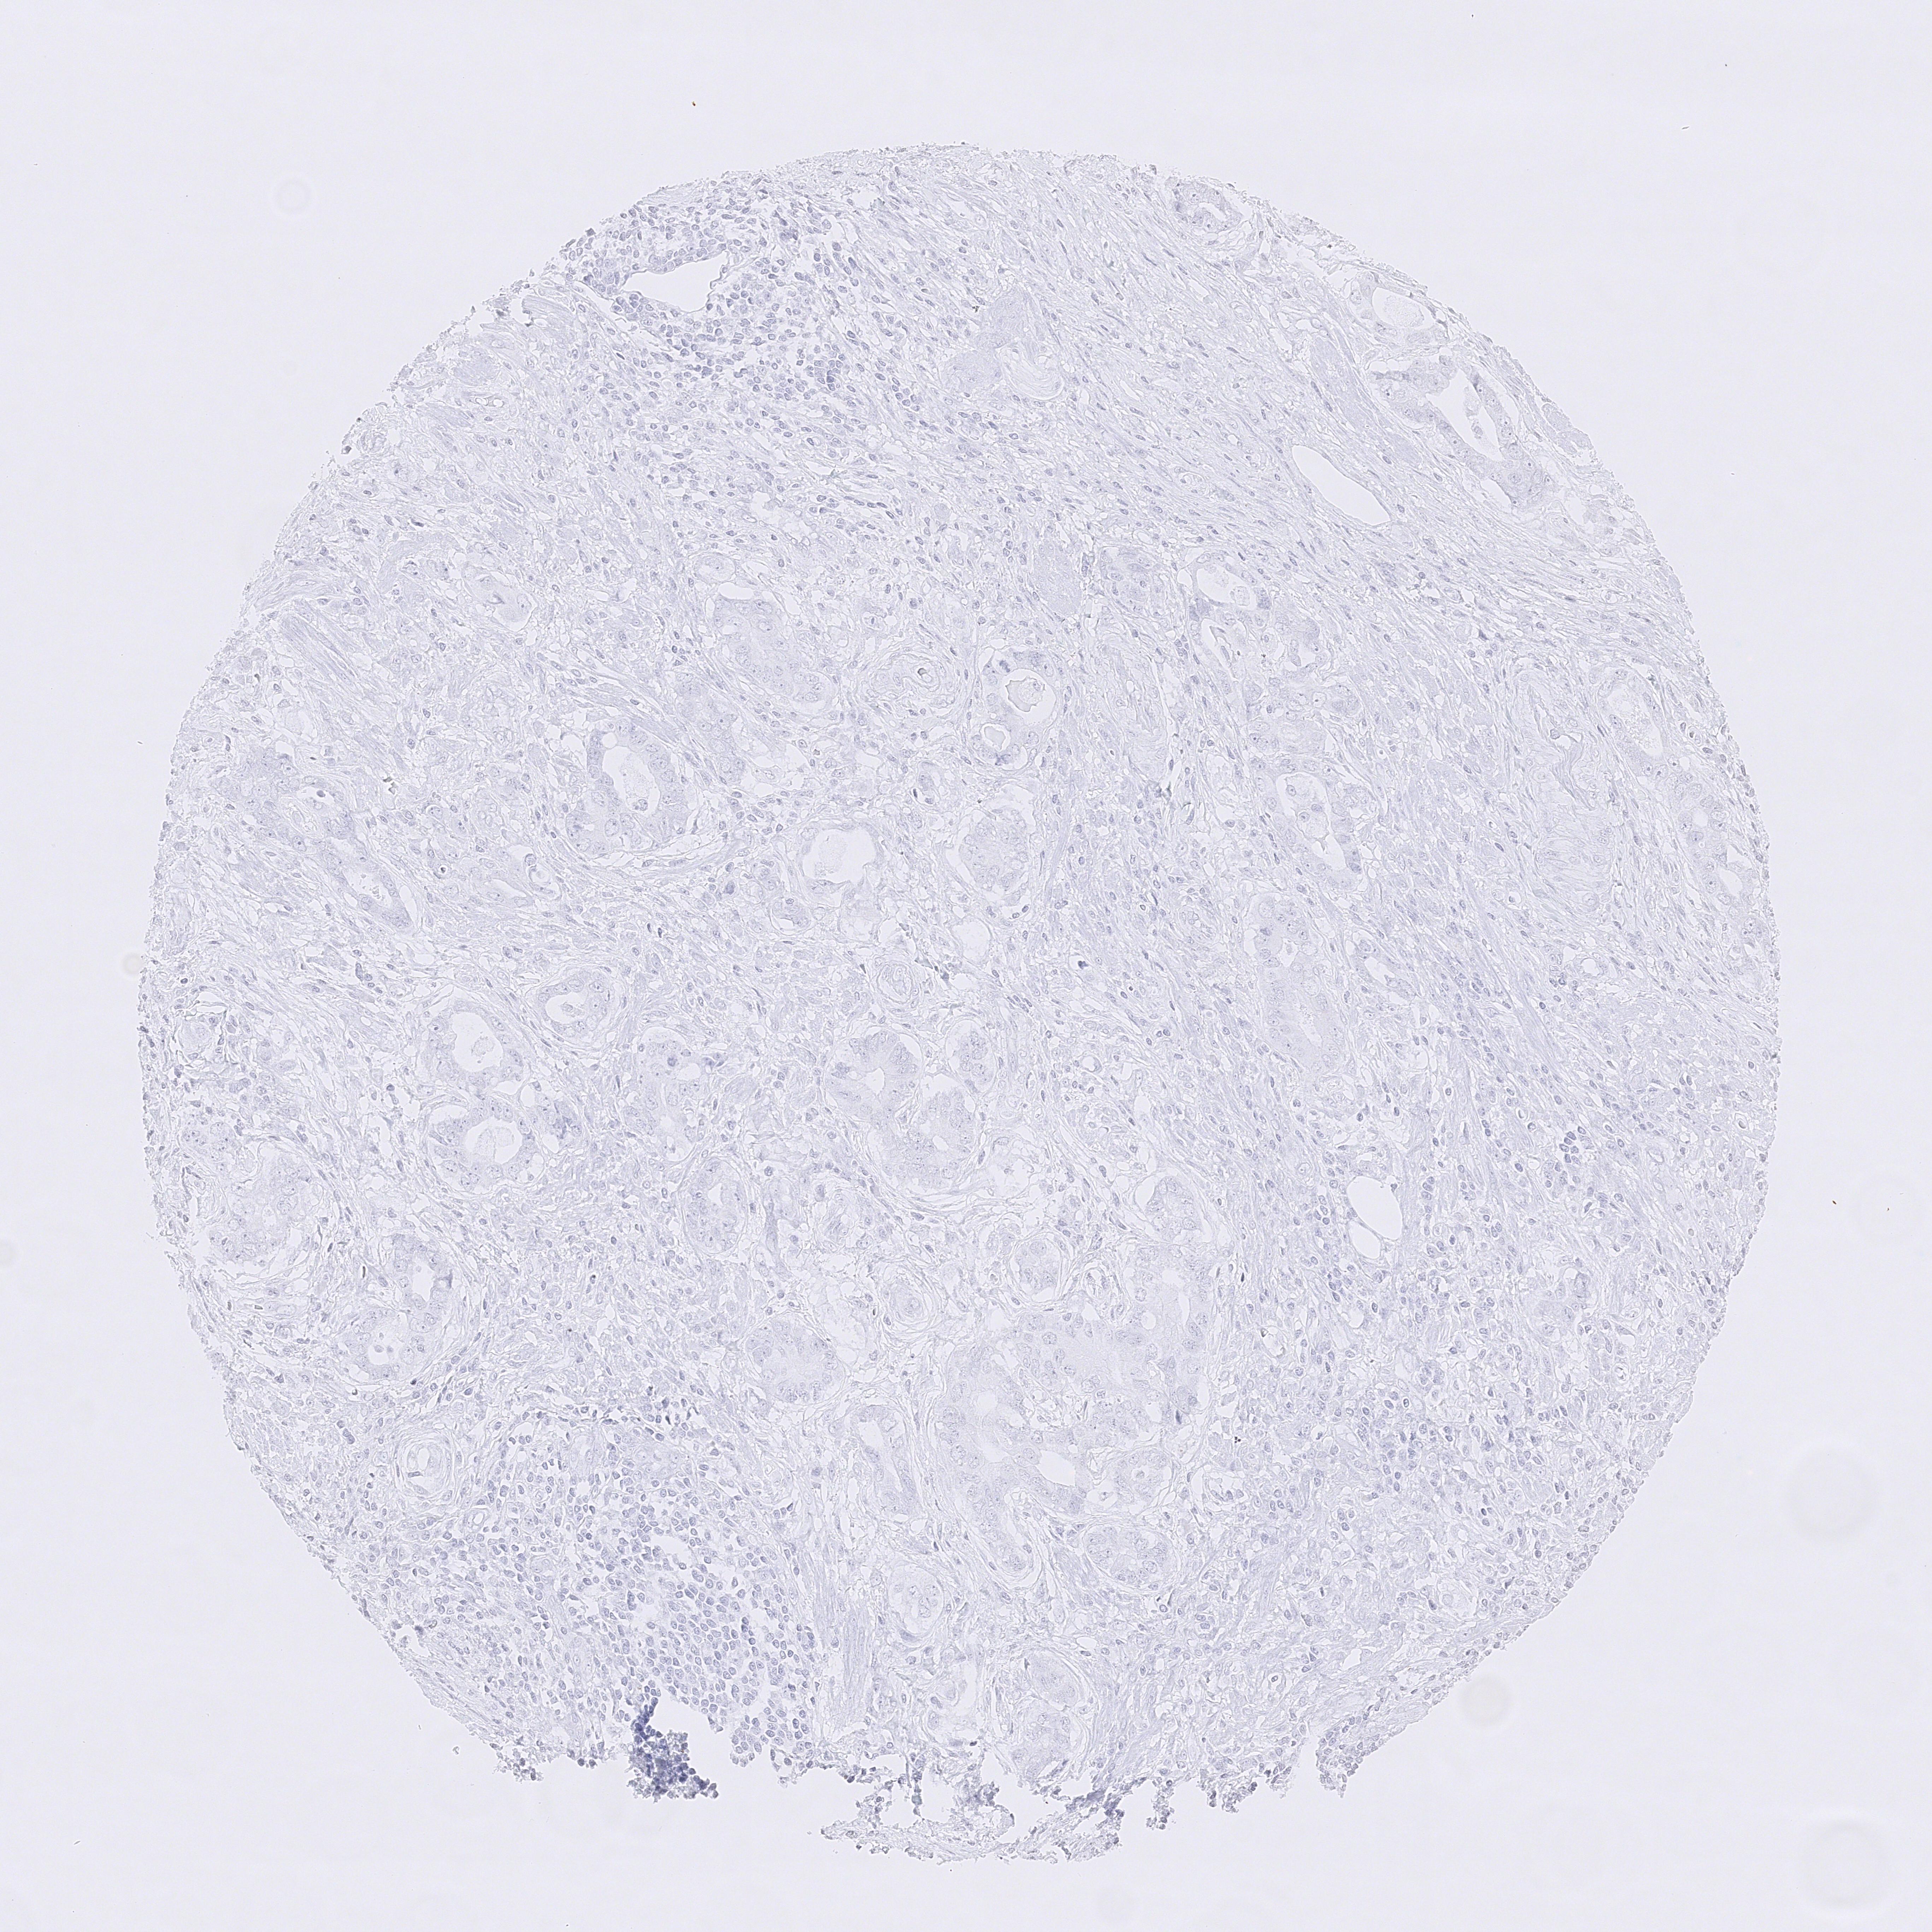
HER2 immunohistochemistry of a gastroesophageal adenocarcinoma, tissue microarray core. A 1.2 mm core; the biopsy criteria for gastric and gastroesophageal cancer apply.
Negative for HER2 by immunohistochemistry (score 0).